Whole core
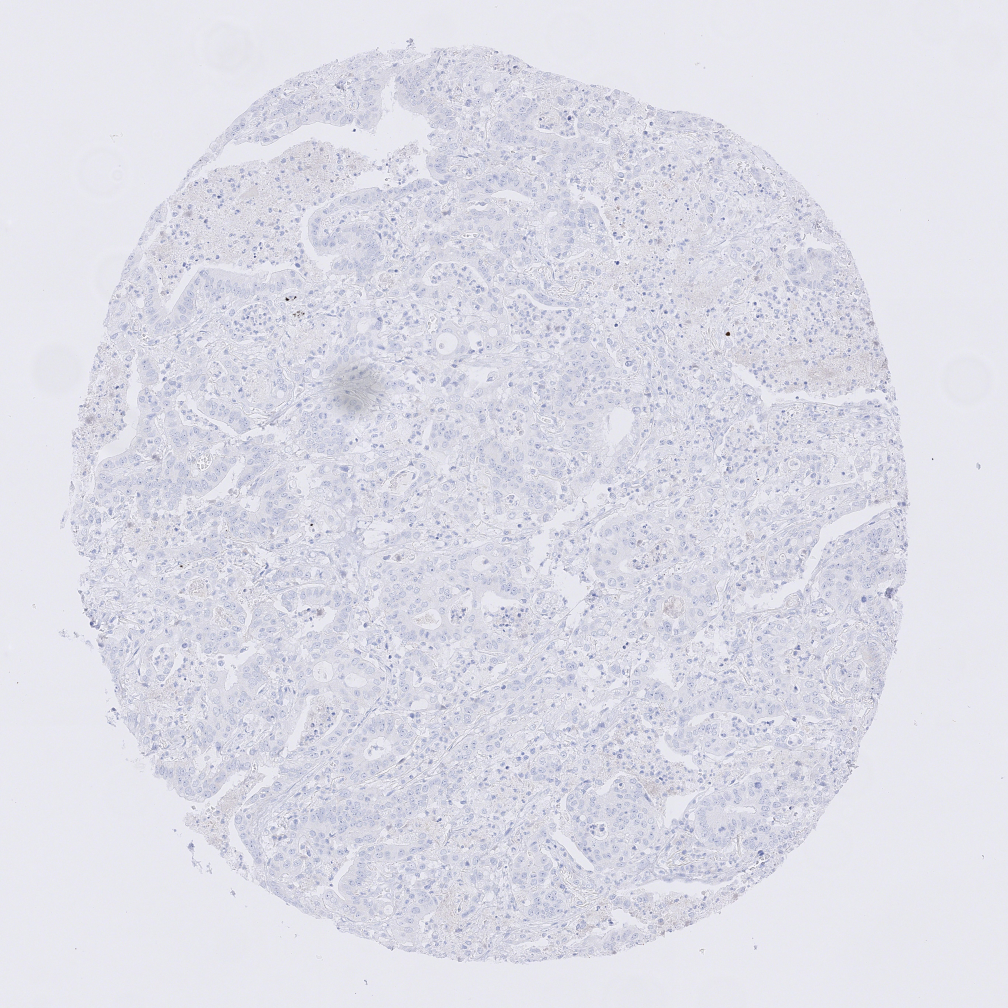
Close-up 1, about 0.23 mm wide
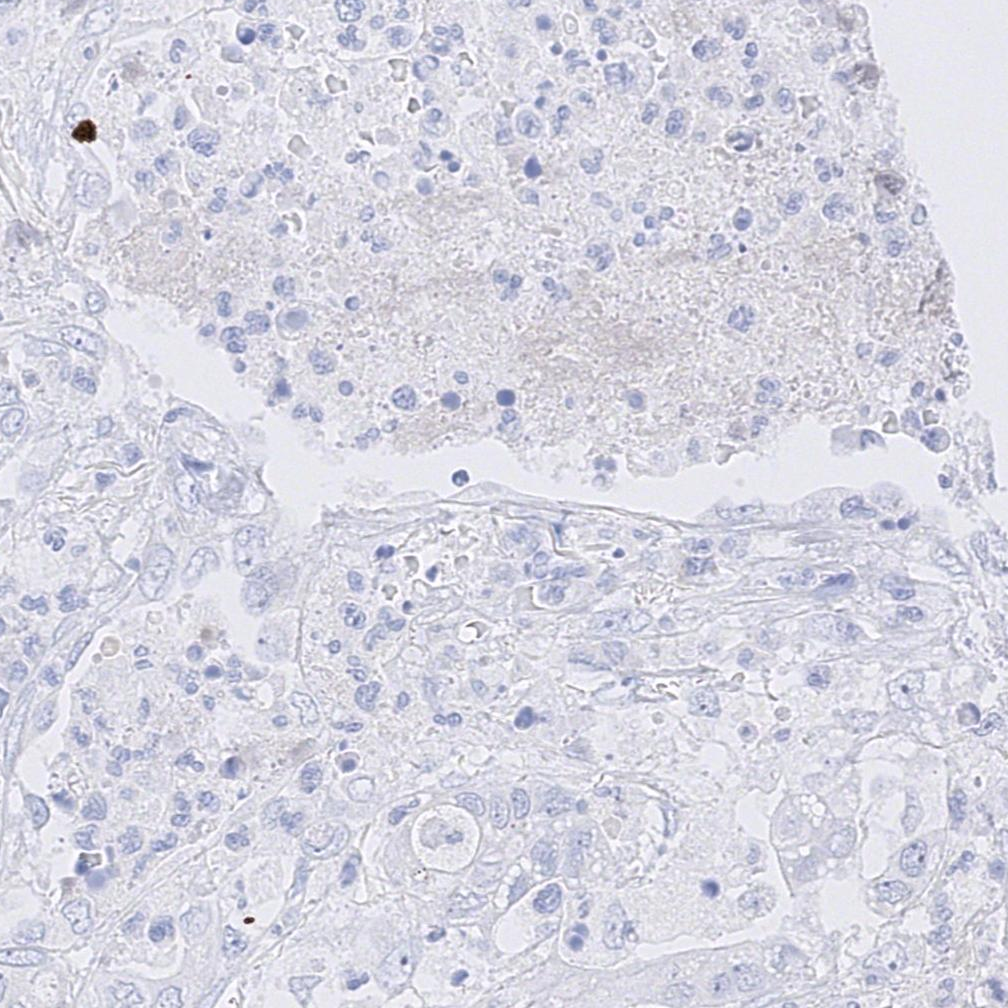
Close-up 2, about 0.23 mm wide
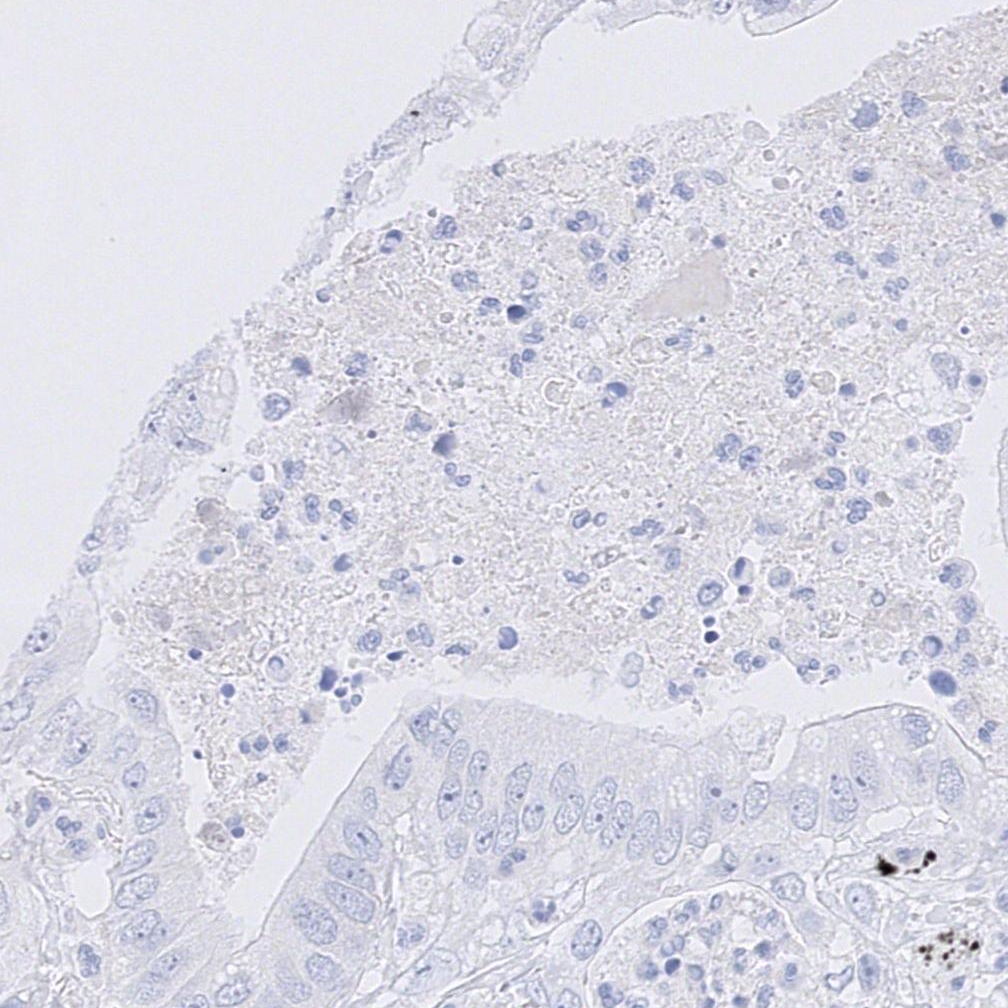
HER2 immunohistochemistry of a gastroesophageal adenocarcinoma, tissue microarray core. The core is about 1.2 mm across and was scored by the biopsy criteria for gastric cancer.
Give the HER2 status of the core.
HER2 status: negative.